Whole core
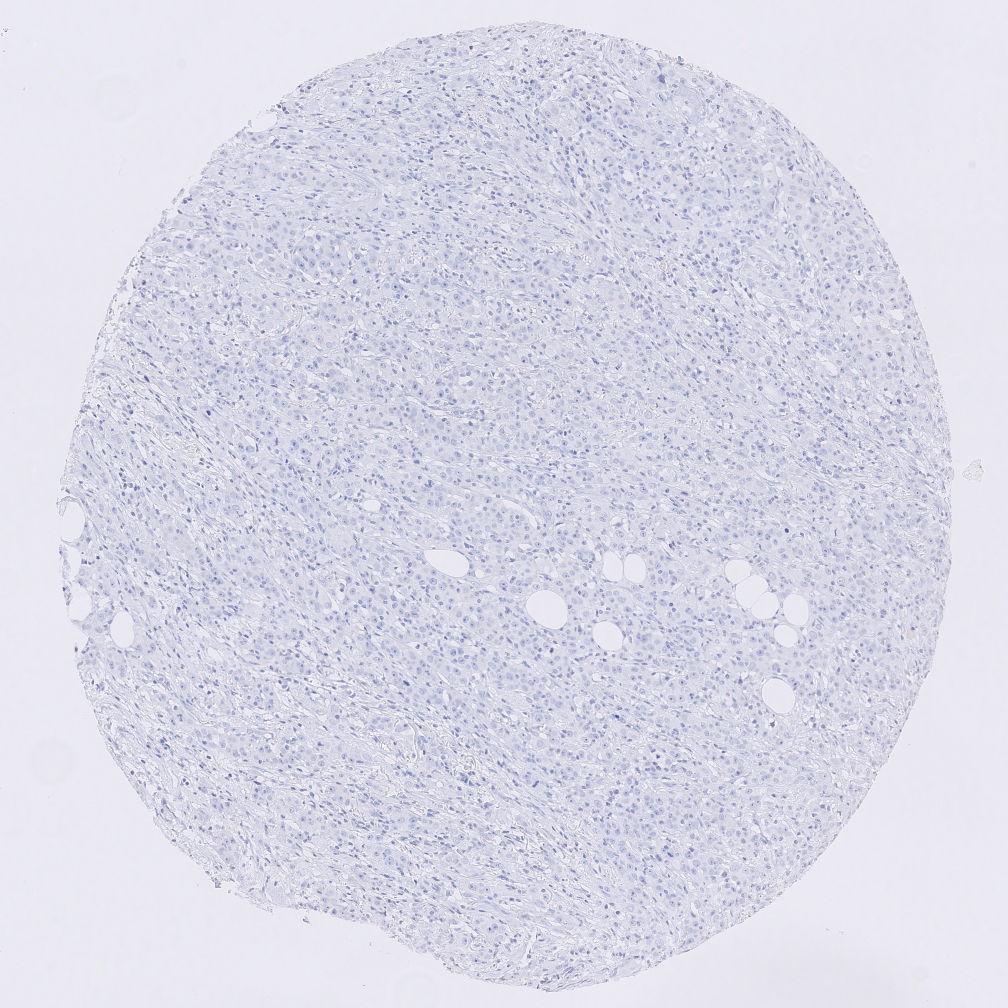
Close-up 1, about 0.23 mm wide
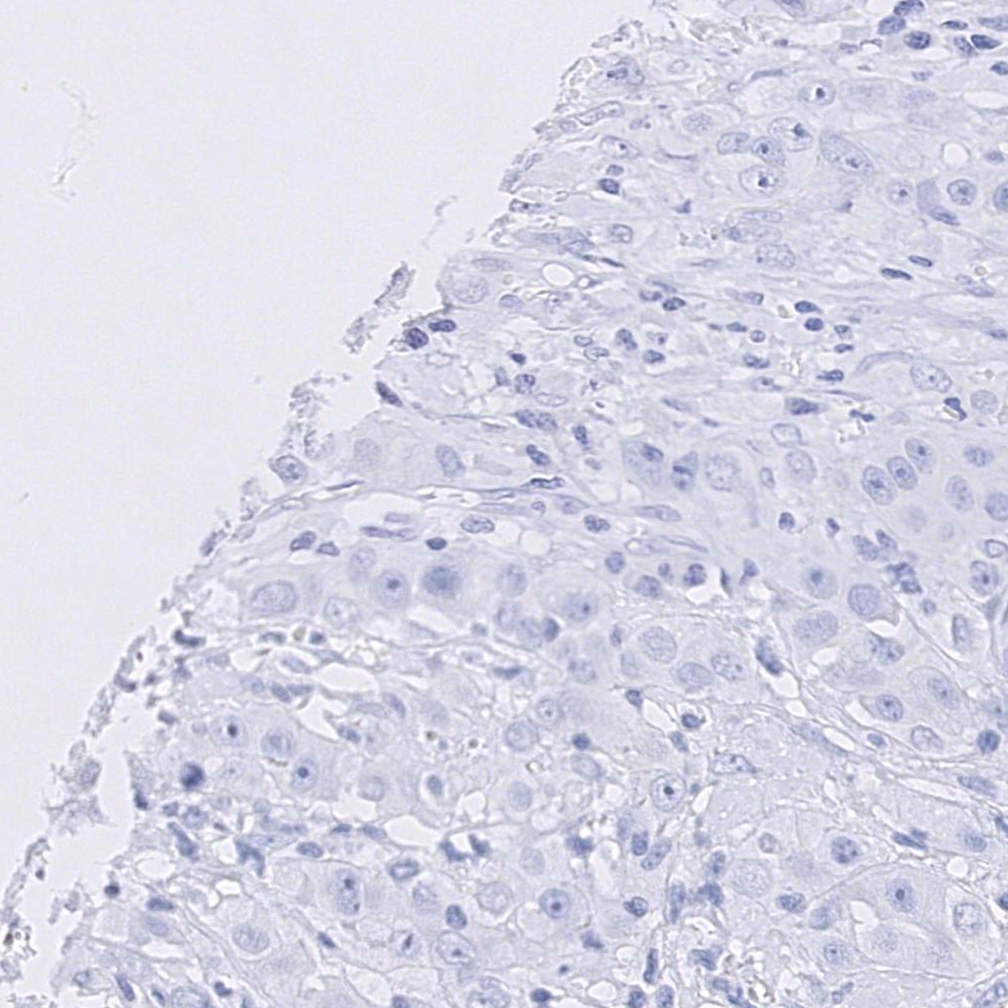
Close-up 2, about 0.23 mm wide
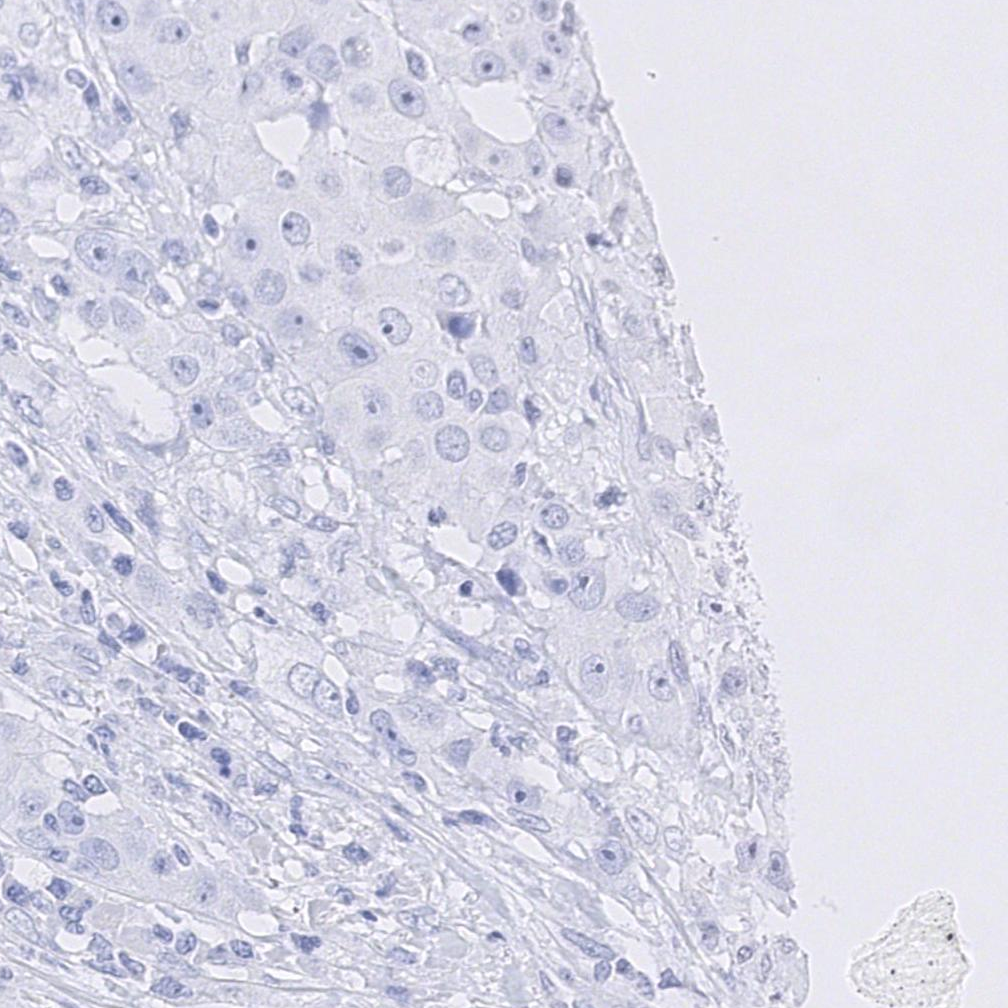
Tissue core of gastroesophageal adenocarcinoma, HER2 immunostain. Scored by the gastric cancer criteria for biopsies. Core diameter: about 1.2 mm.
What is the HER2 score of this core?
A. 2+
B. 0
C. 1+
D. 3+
B. 0